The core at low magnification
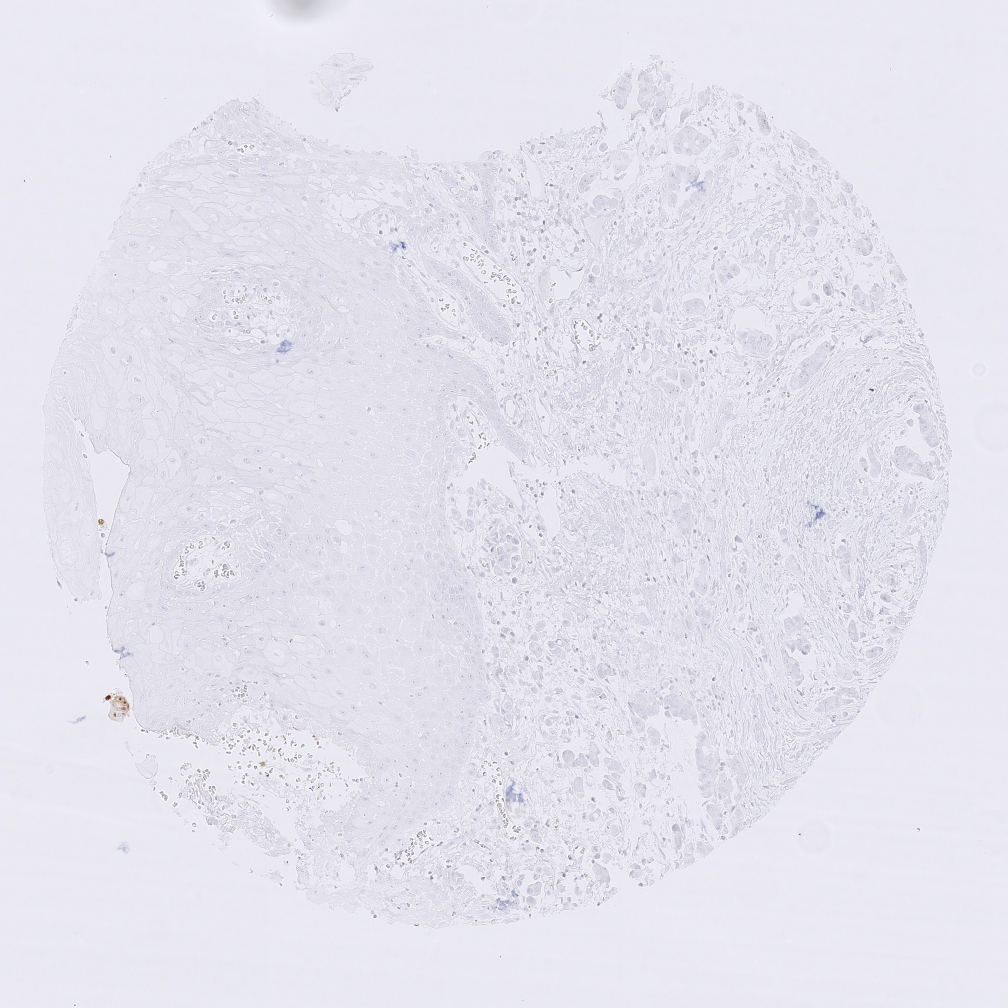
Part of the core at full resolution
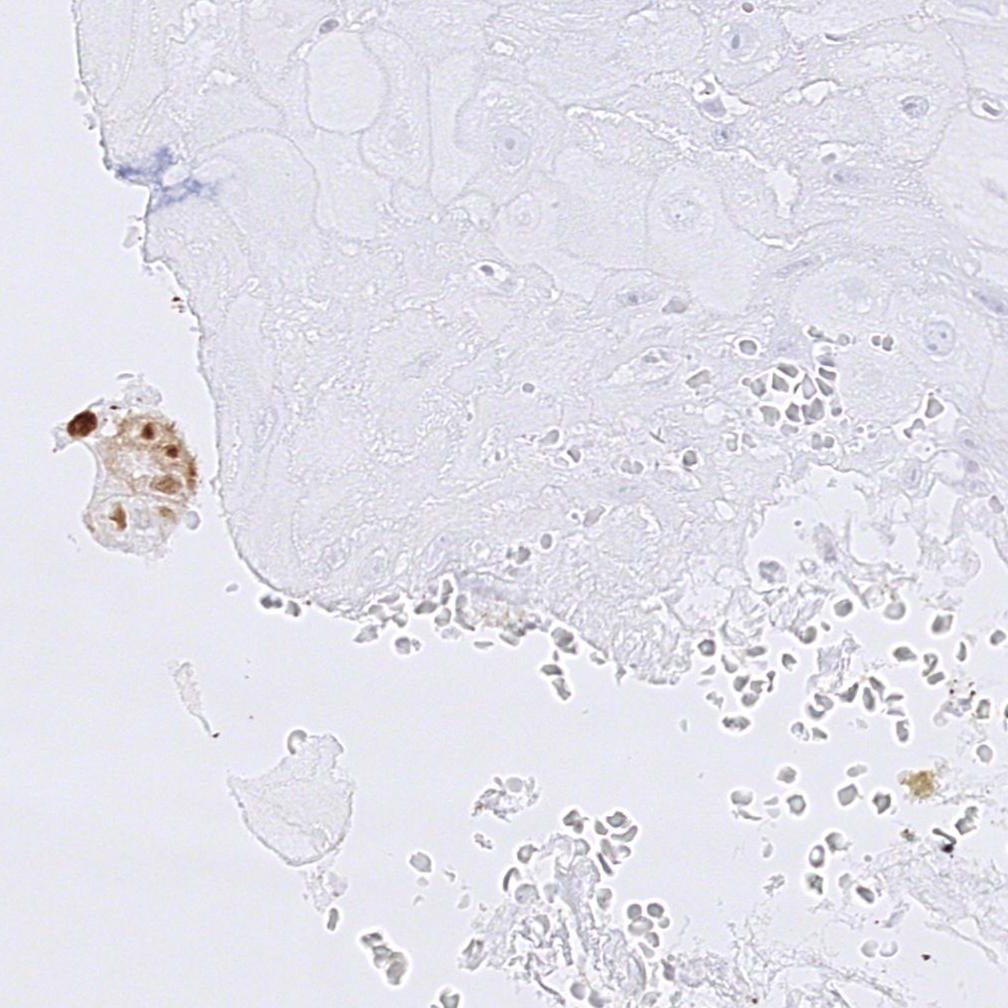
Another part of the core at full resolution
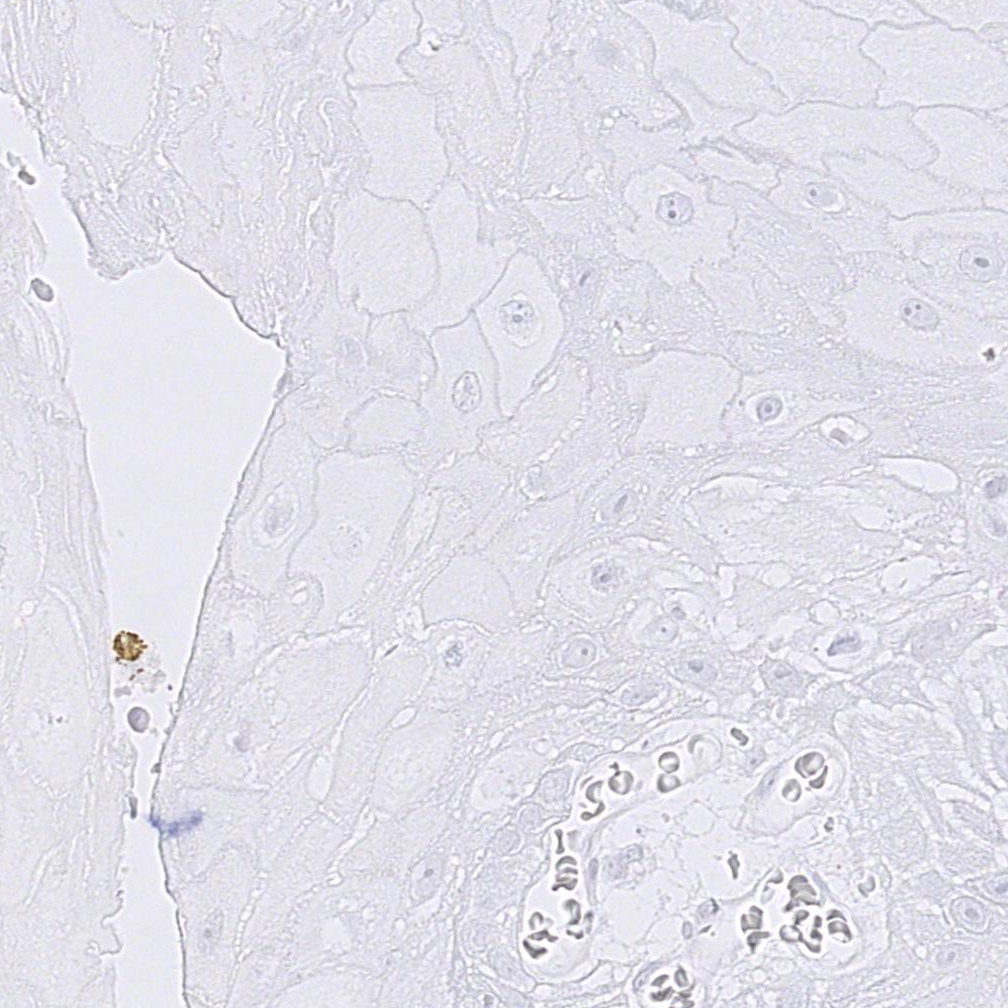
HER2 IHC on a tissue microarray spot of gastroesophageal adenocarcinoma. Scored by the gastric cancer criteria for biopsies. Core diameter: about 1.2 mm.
{"her2_ihc_score": "0", "interpretation": "negative"}